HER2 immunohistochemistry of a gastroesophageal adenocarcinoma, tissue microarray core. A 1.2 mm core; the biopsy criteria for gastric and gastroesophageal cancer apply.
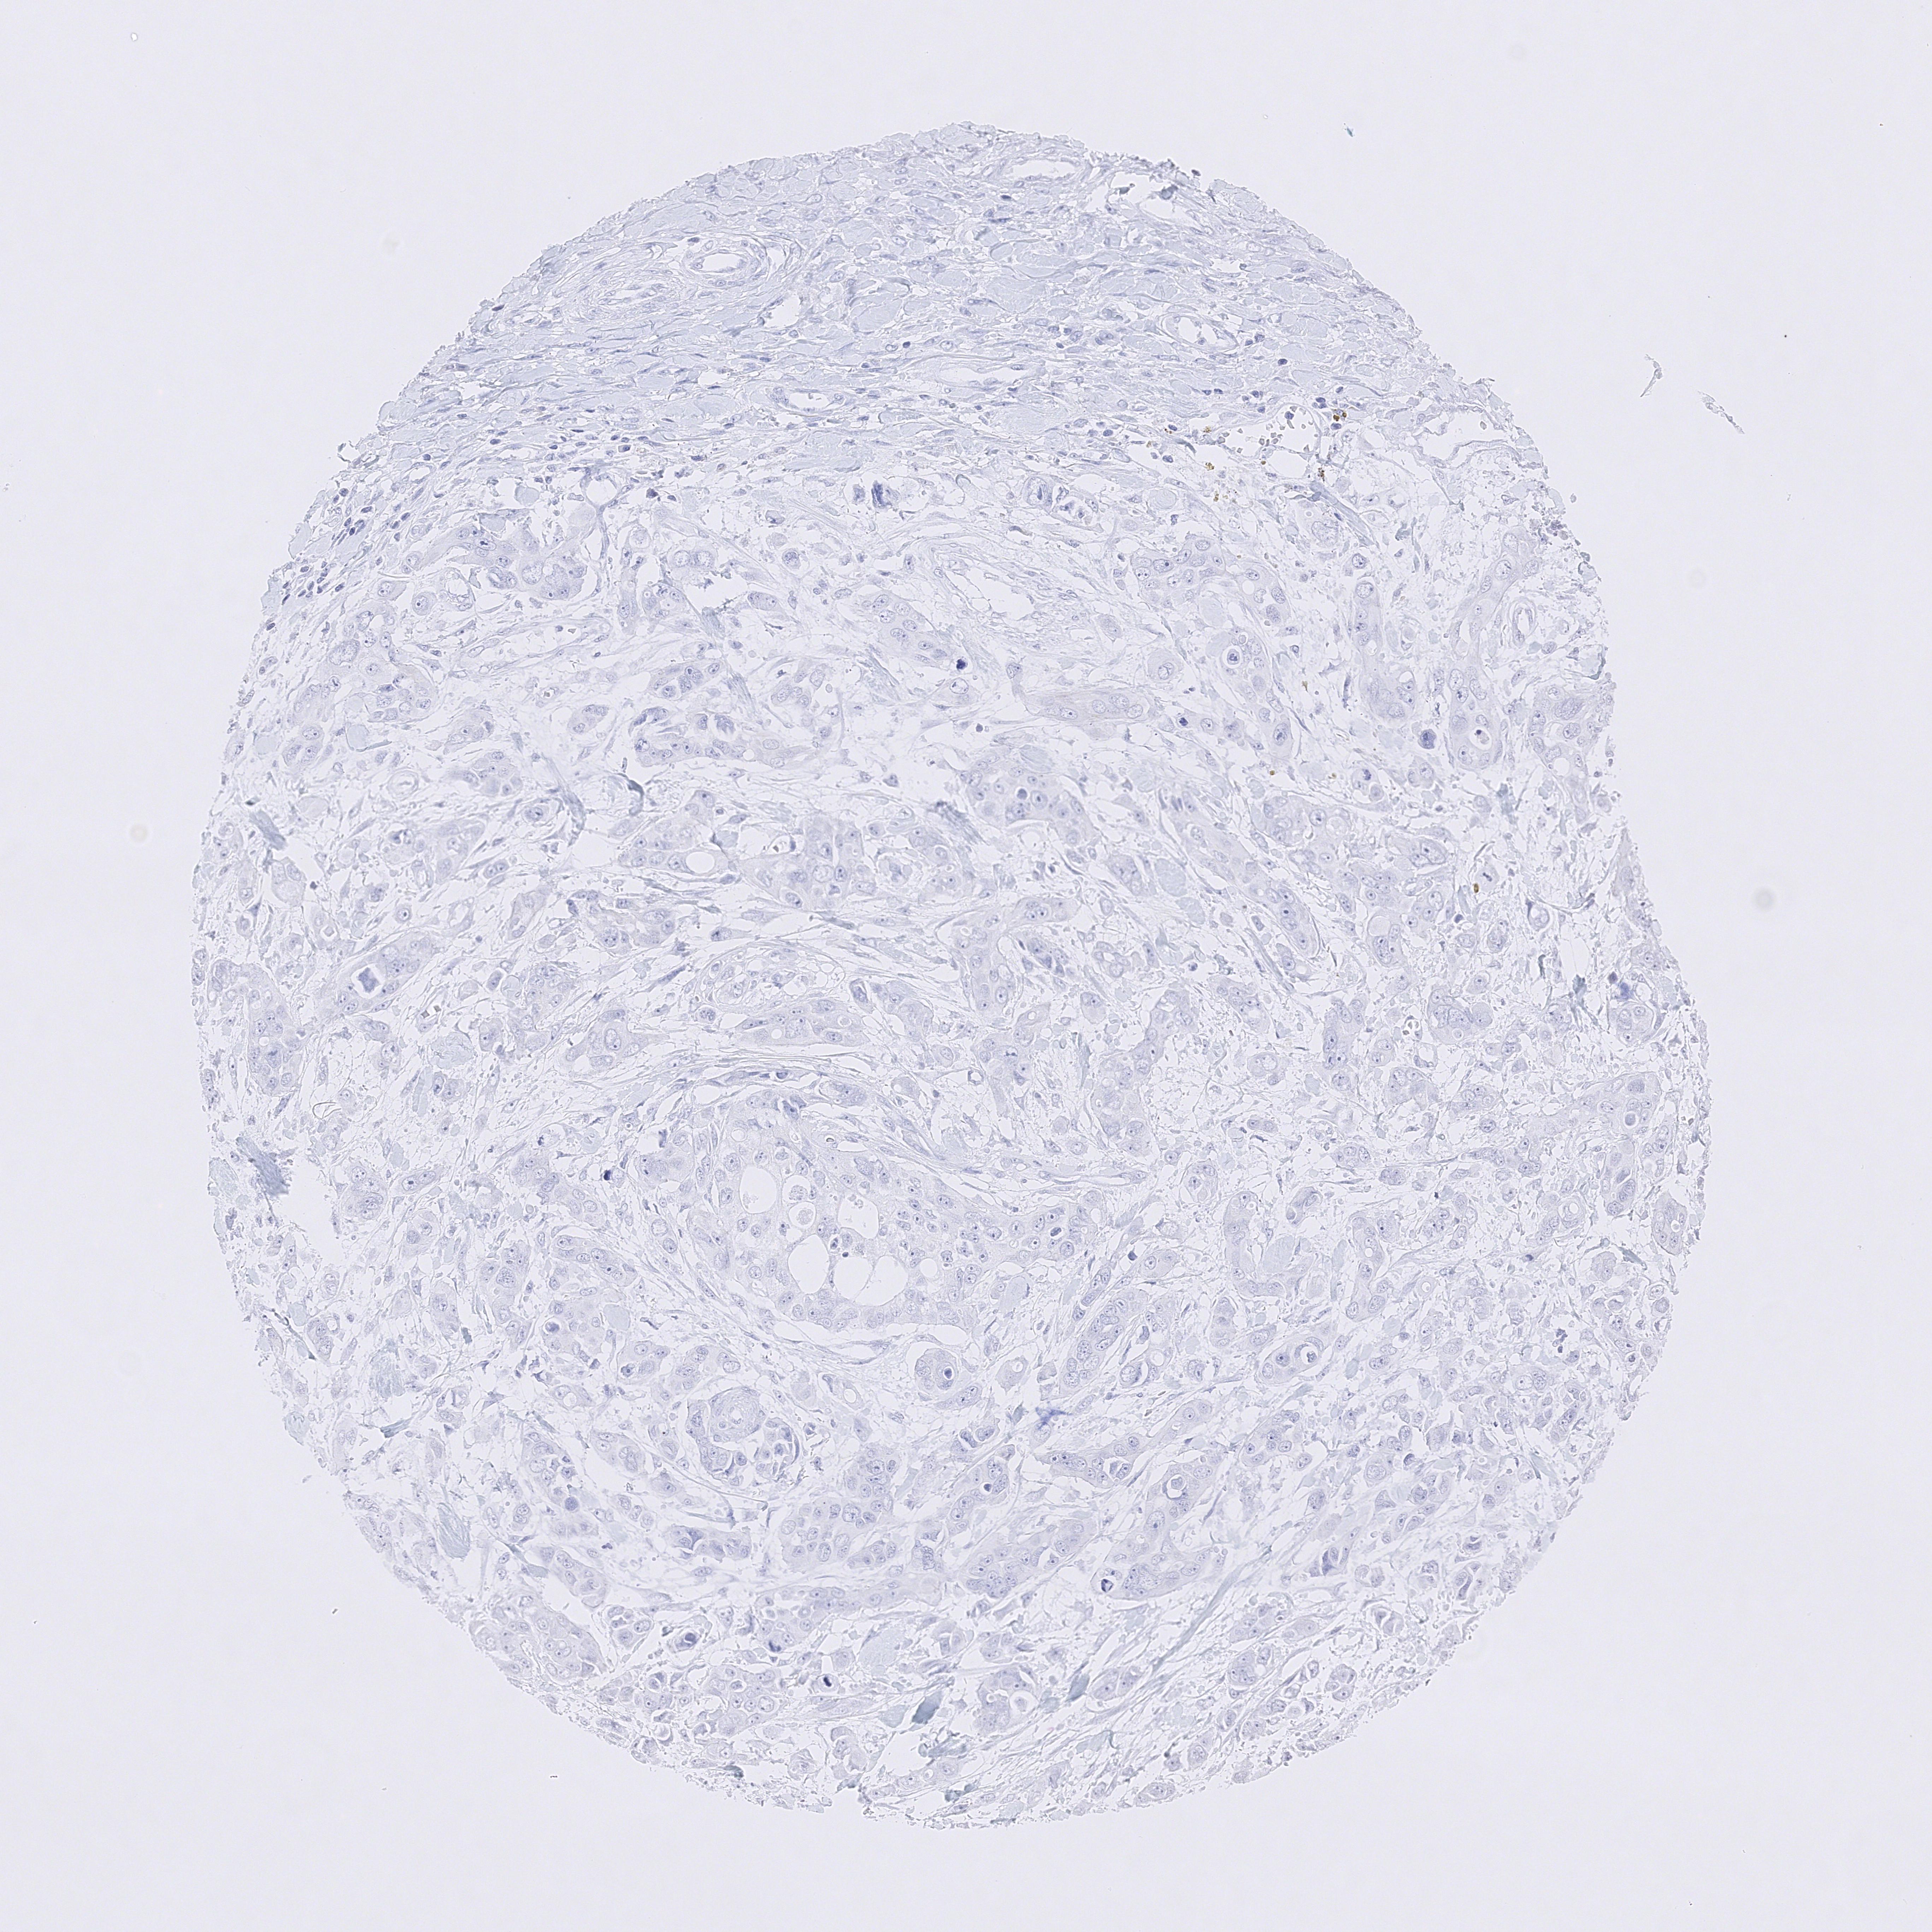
Score 0, which is negative.